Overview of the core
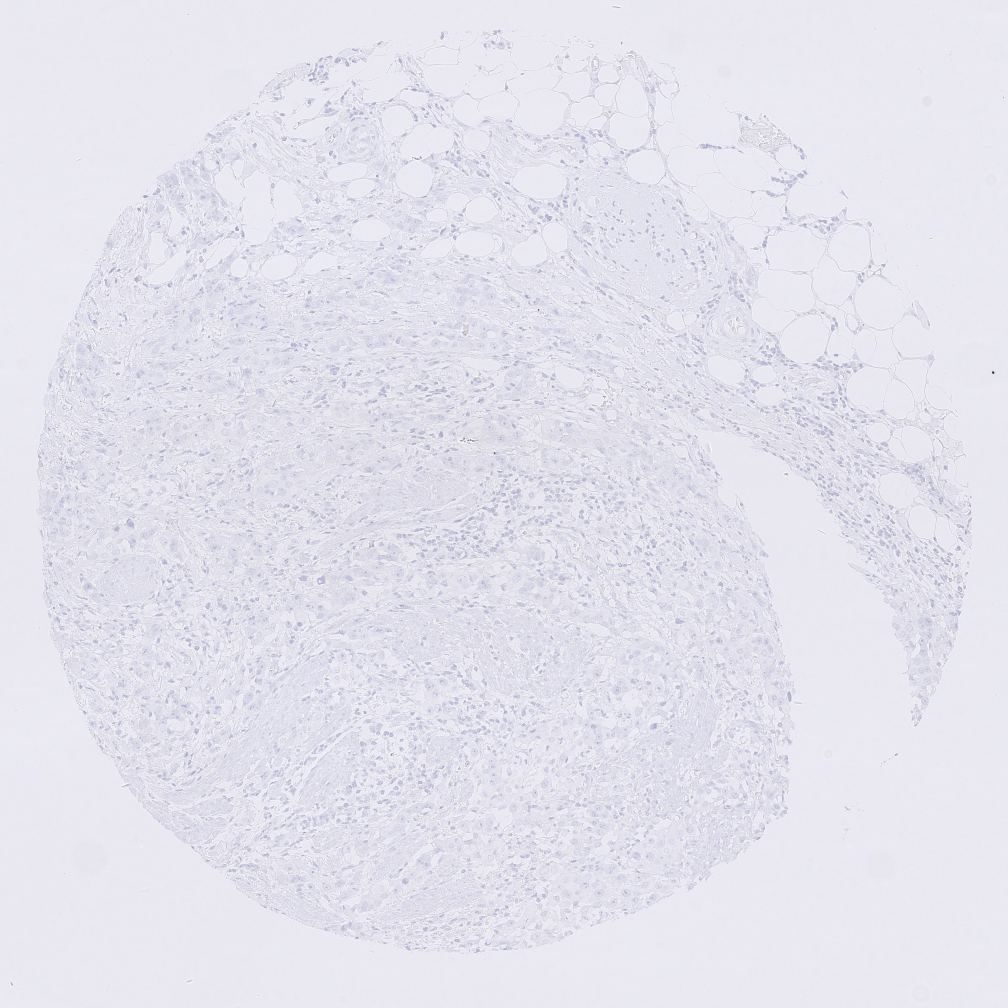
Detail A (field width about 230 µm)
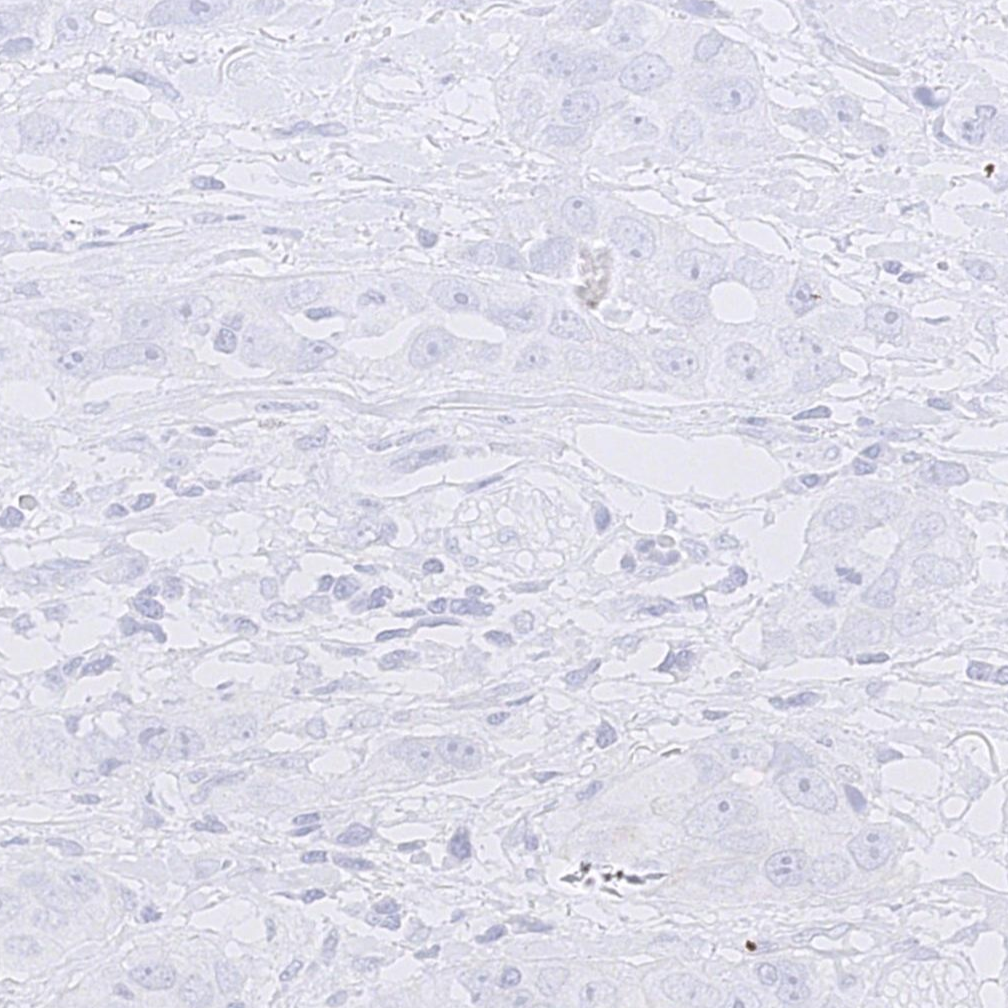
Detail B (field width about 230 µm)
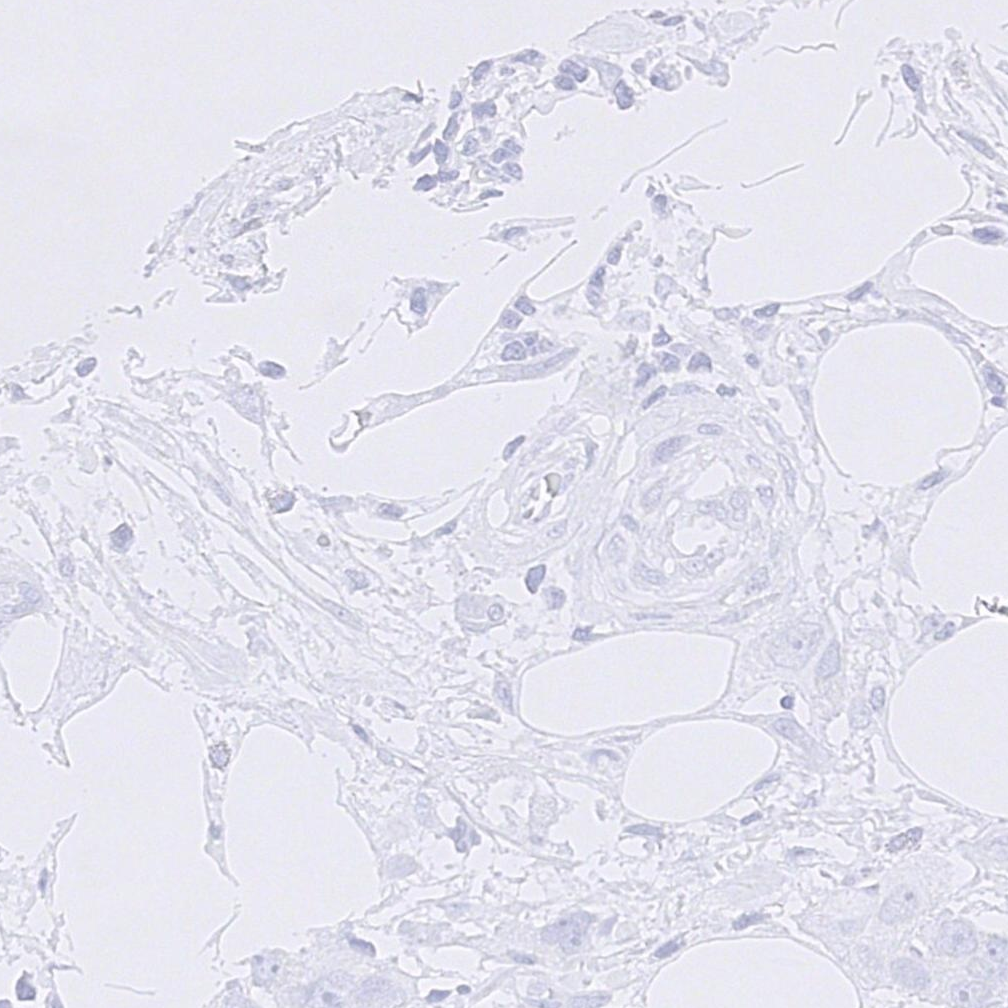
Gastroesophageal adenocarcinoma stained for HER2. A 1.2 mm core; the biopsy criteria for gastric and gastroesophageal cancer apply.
IHC score 0, defined as no membrane staining, or staining in fewer than 5 tumor cells. The result is negative.